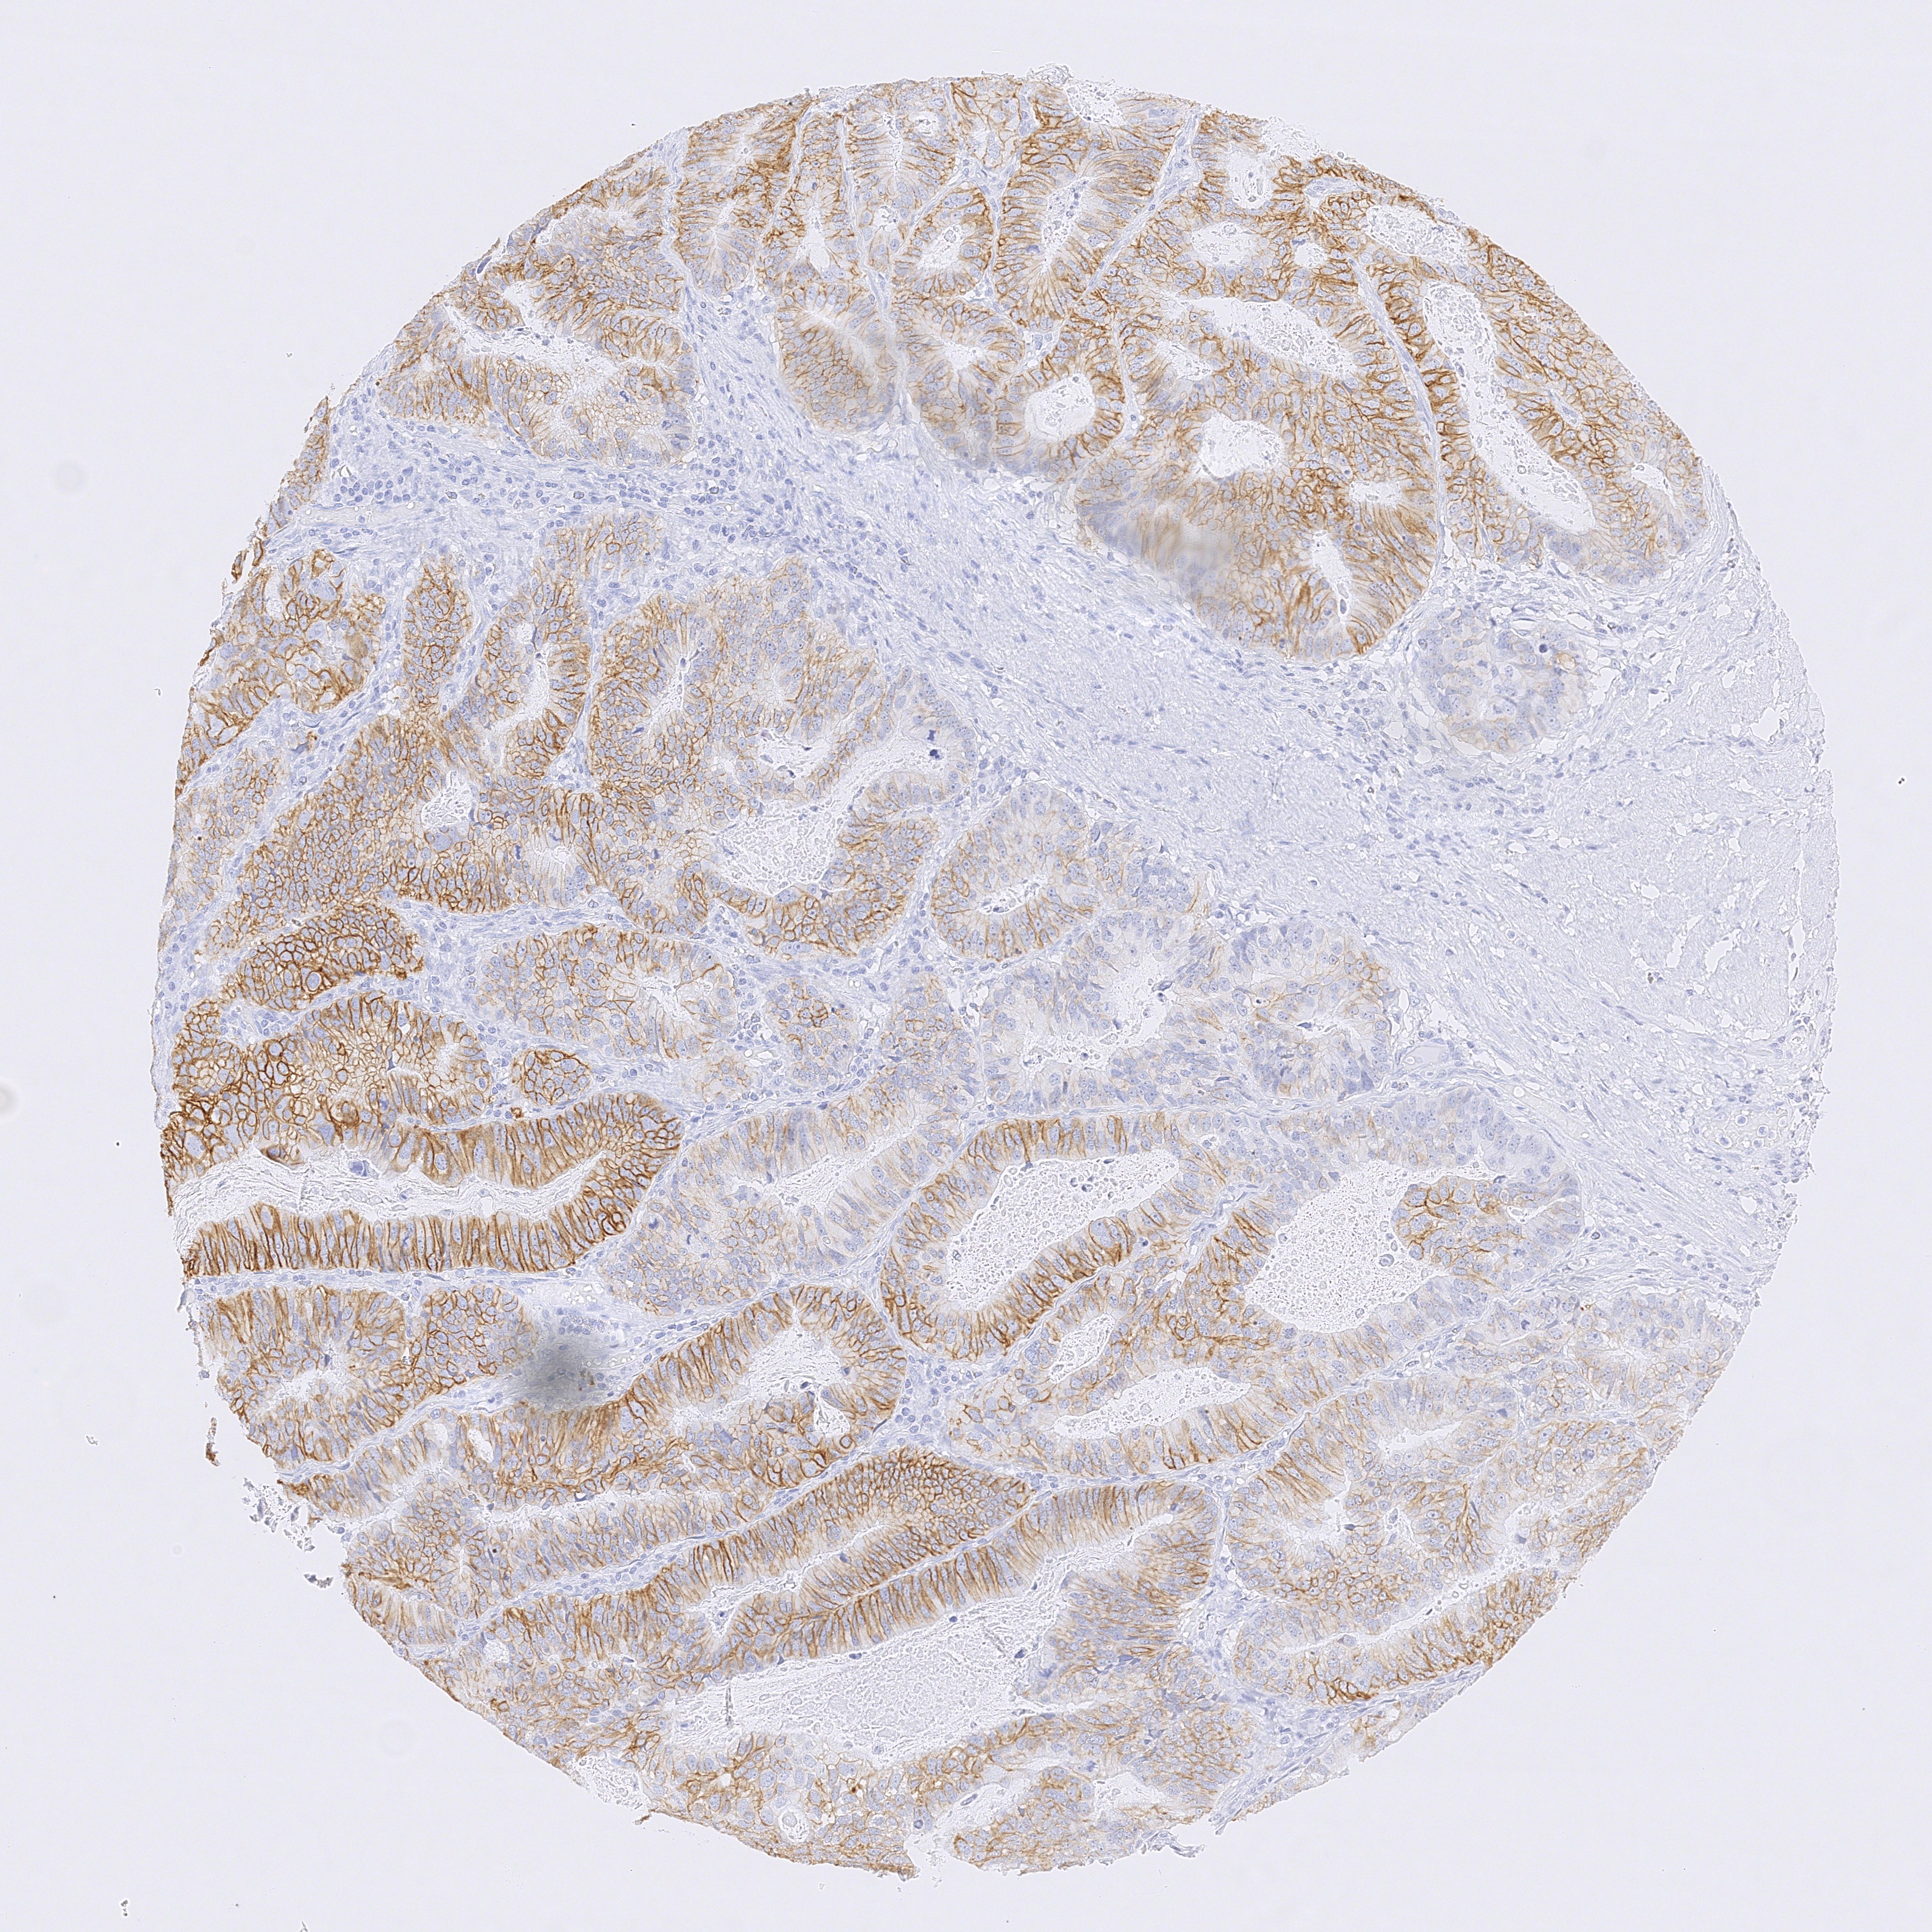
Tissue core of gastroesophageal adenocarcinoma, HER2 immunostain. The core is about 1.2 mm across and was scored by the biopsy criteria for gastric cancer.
HER2 IHC score: 2+
Interpretation: equivocal. In situ hybridization is needed.
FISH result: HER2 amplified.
Final HER2 status: positive.